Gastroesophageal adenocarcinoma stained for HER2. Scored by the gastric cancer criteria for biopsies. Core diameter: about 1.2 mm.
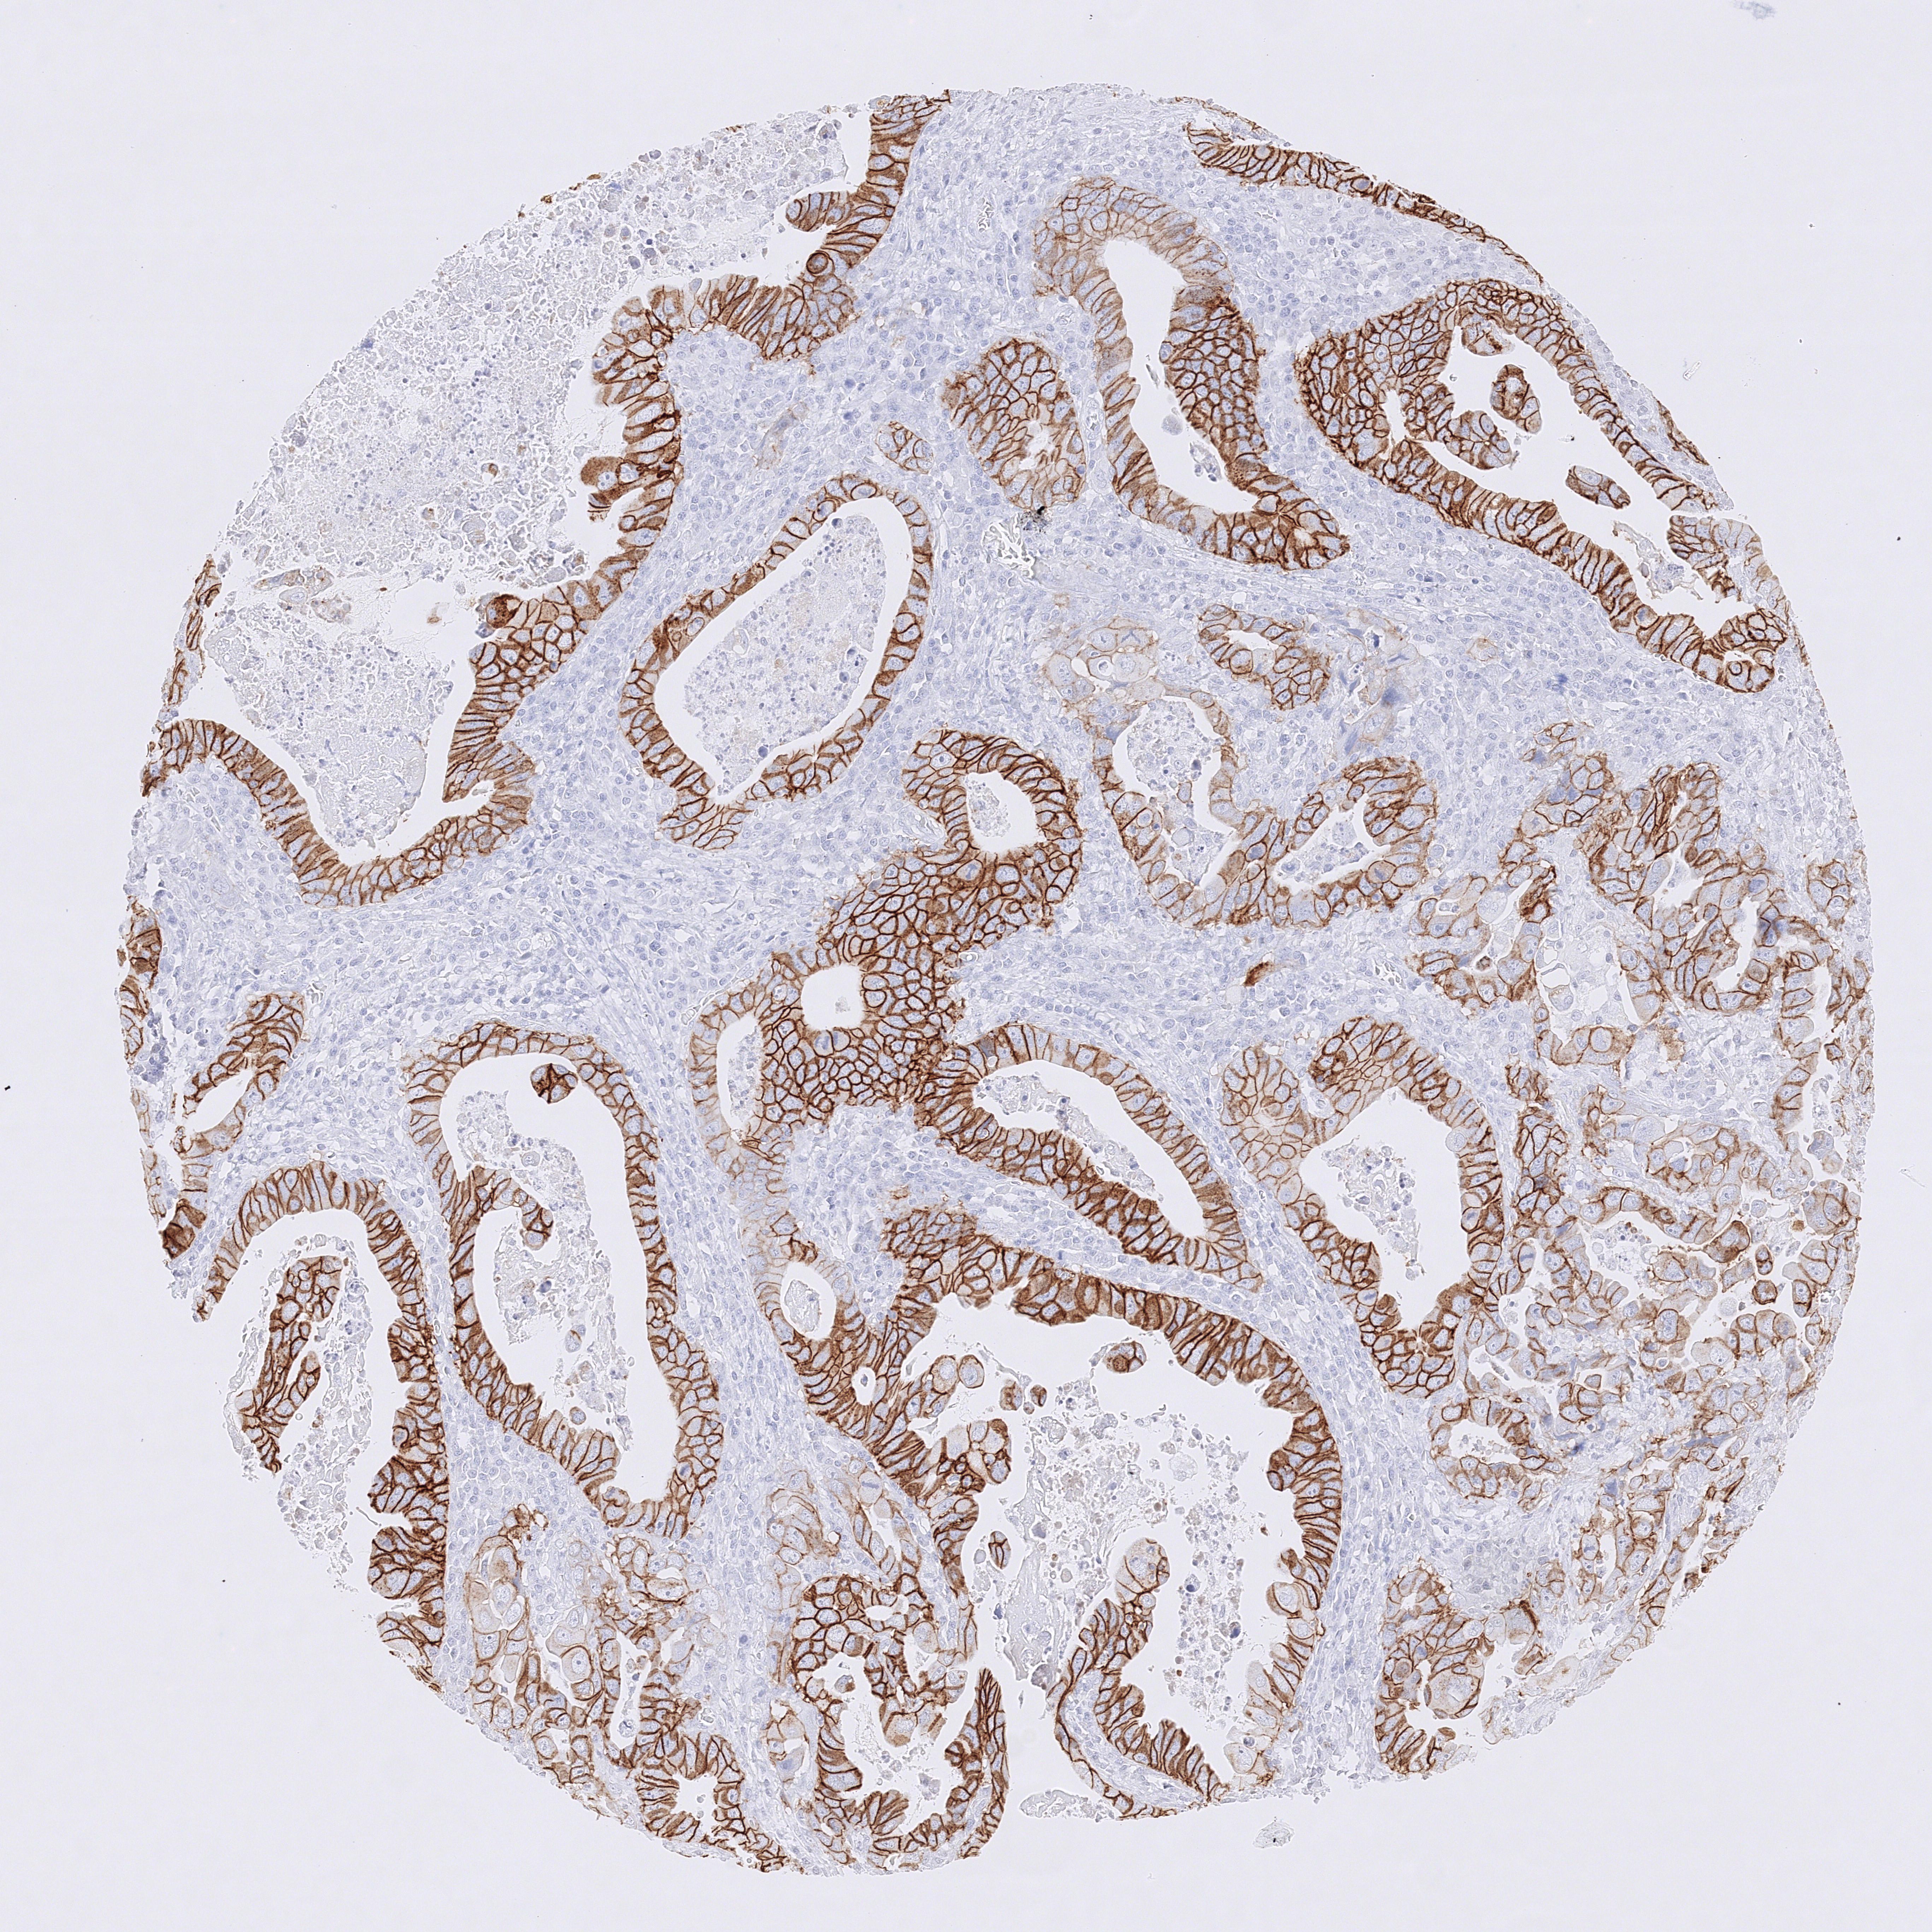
Positive for HER2 by immunohistochemistry (score 3+).